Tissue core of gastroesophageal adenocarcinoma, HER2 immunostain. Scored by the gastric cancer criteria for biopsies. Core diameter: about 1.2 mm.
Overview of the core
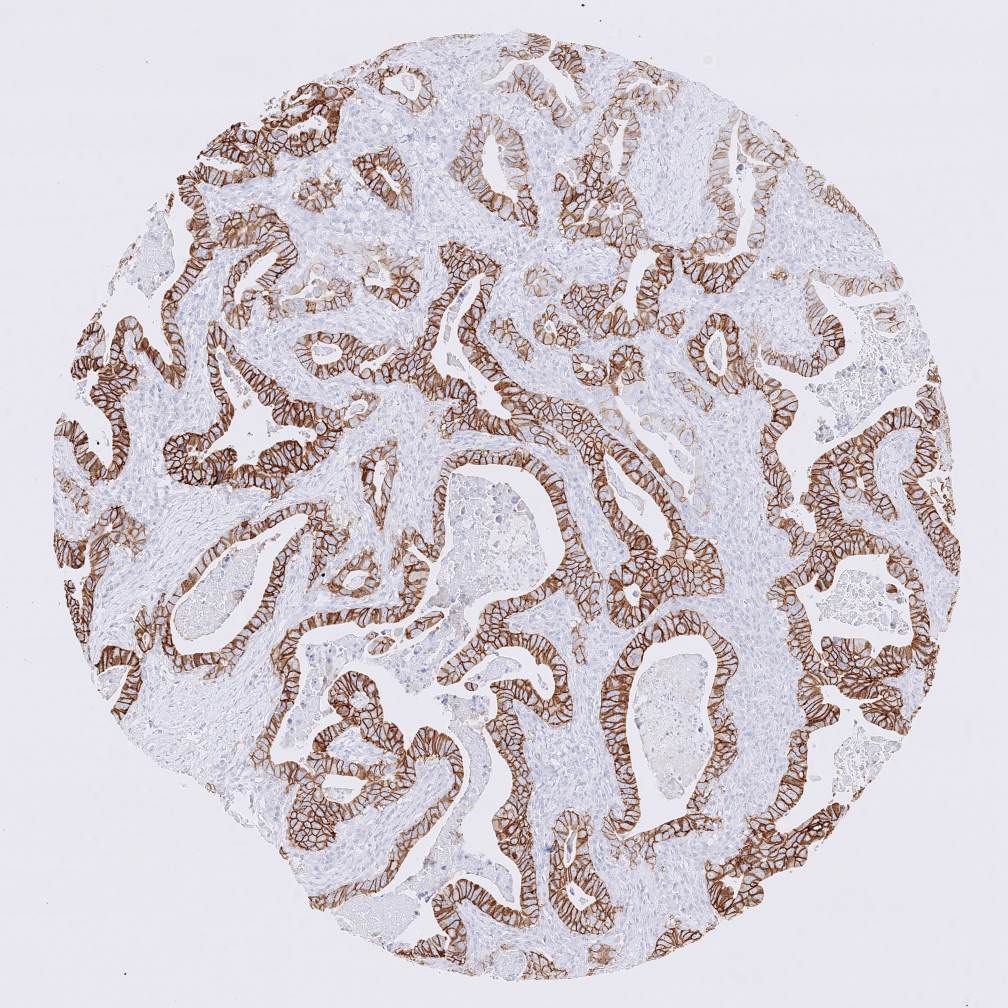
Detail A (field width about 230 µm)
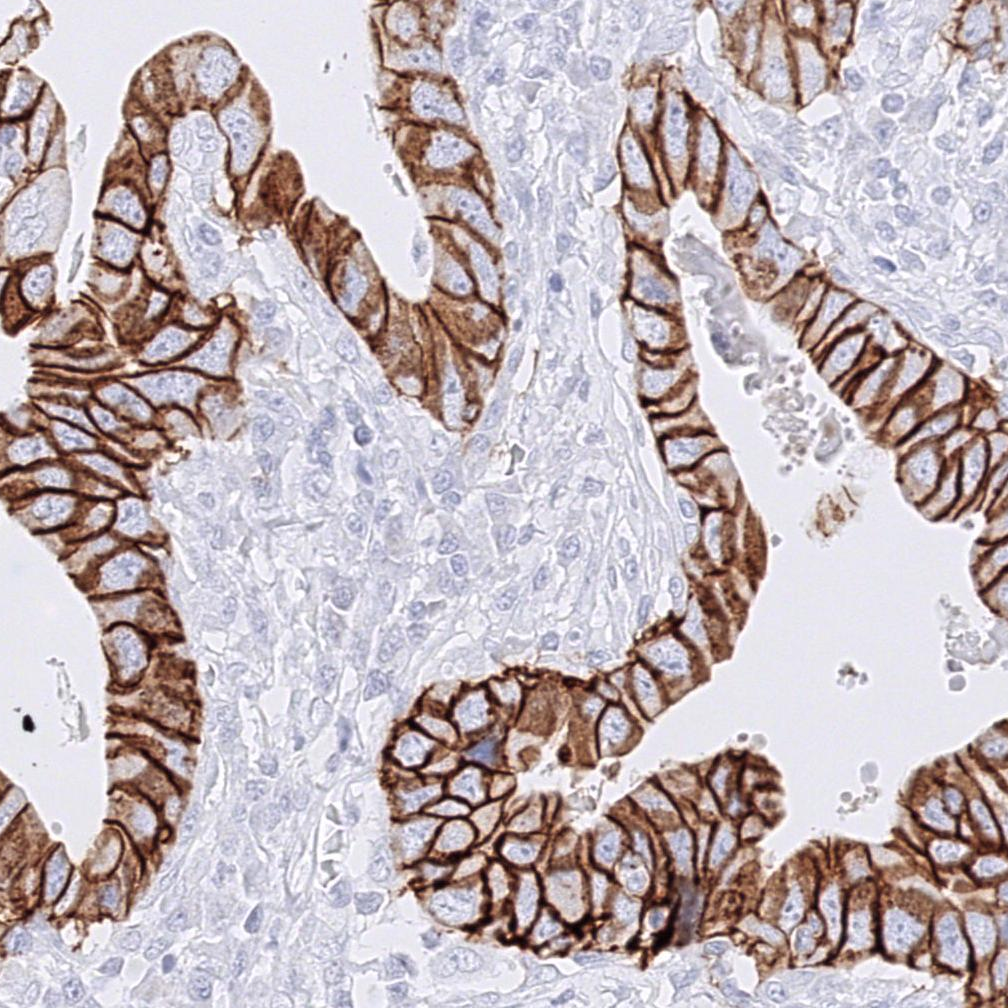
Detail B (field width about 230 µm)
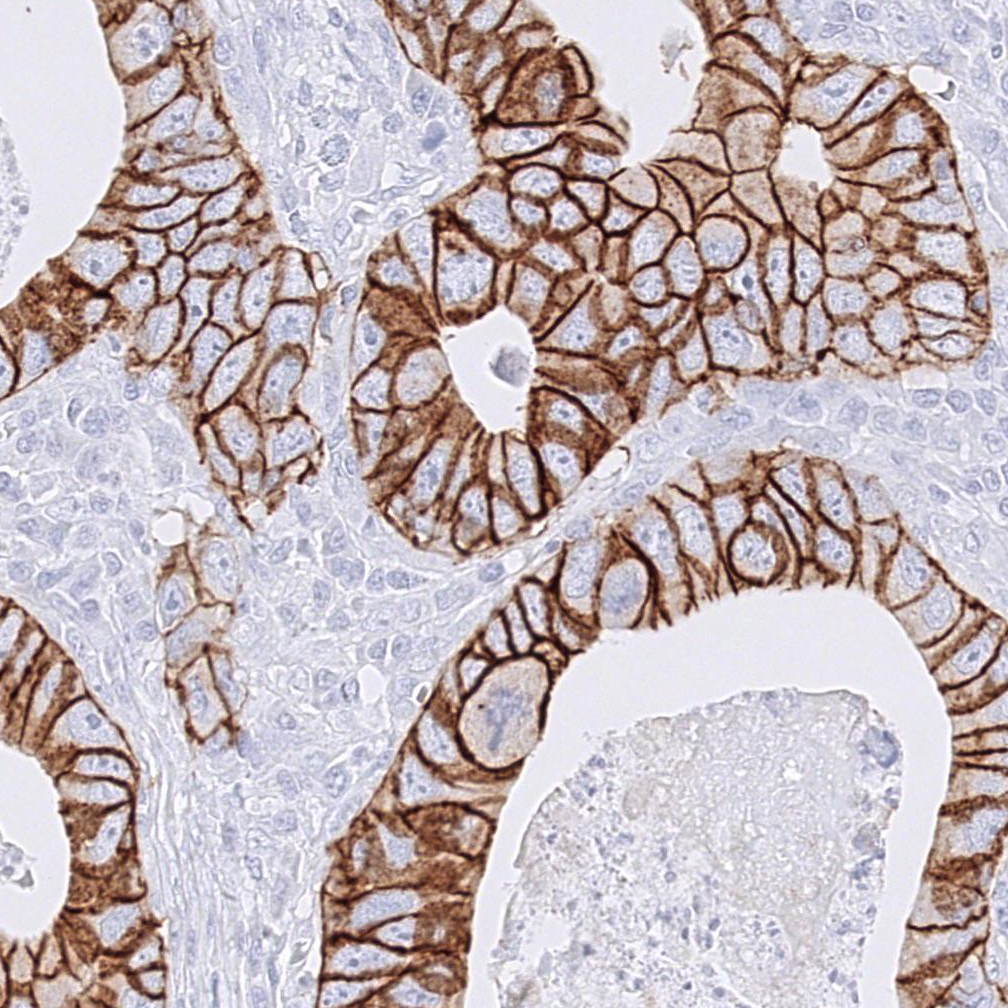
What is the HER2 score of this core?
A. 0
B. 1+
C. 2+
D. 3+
D. 3+